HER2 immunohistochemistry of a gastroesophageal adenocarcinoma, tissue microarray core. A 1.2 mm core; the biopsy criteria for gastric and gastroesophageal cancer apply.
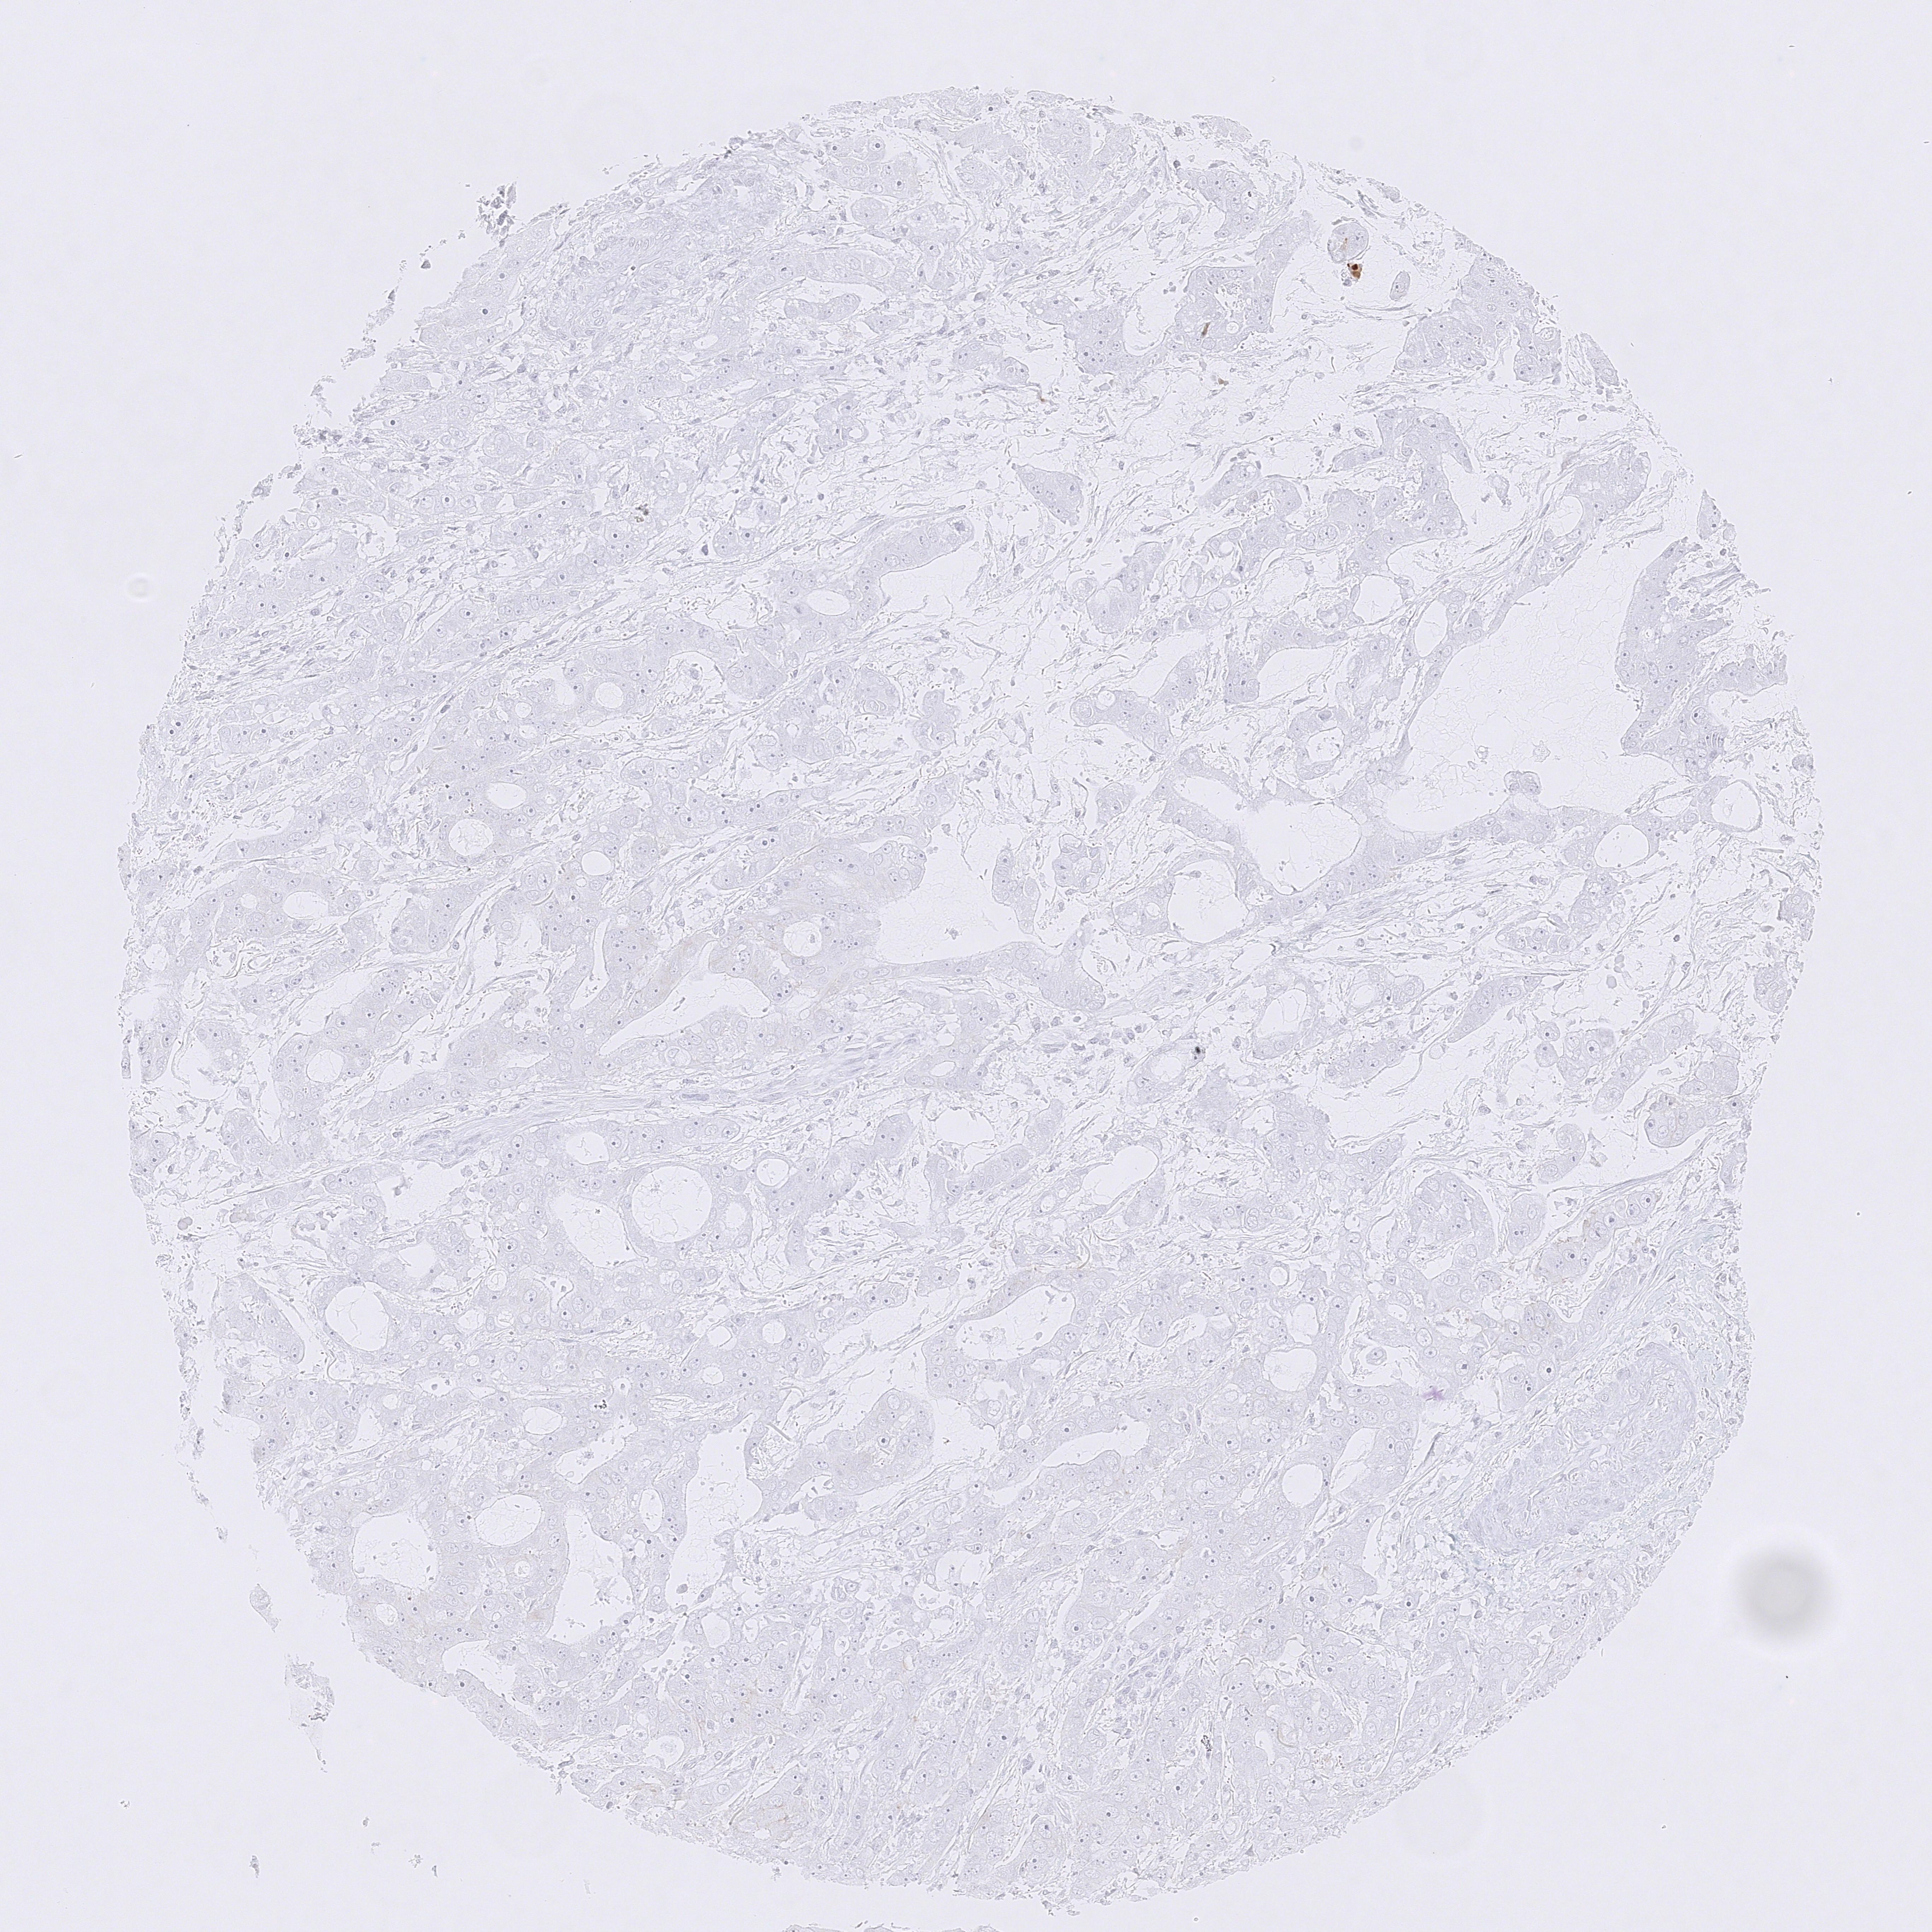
HER2 score: 0, negative. This score means no membrane staining, or staining in fewer than 5 tumor cells.